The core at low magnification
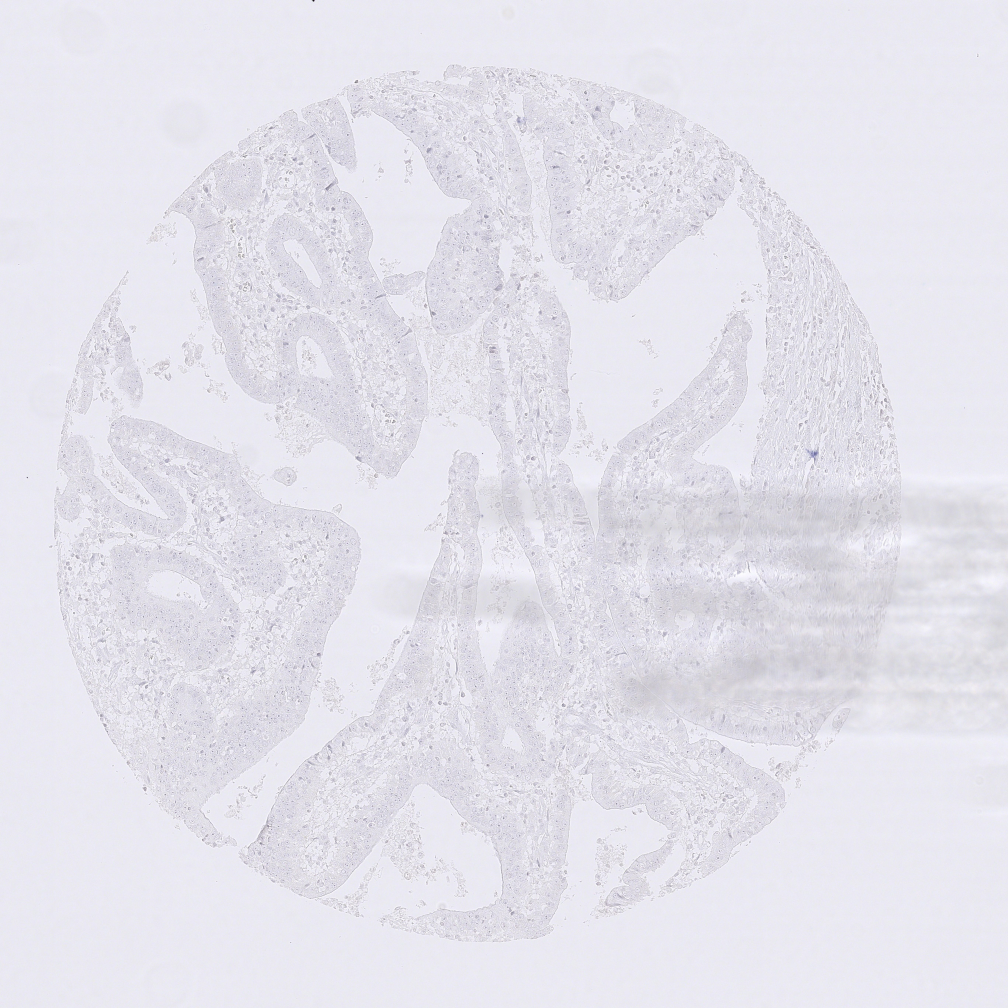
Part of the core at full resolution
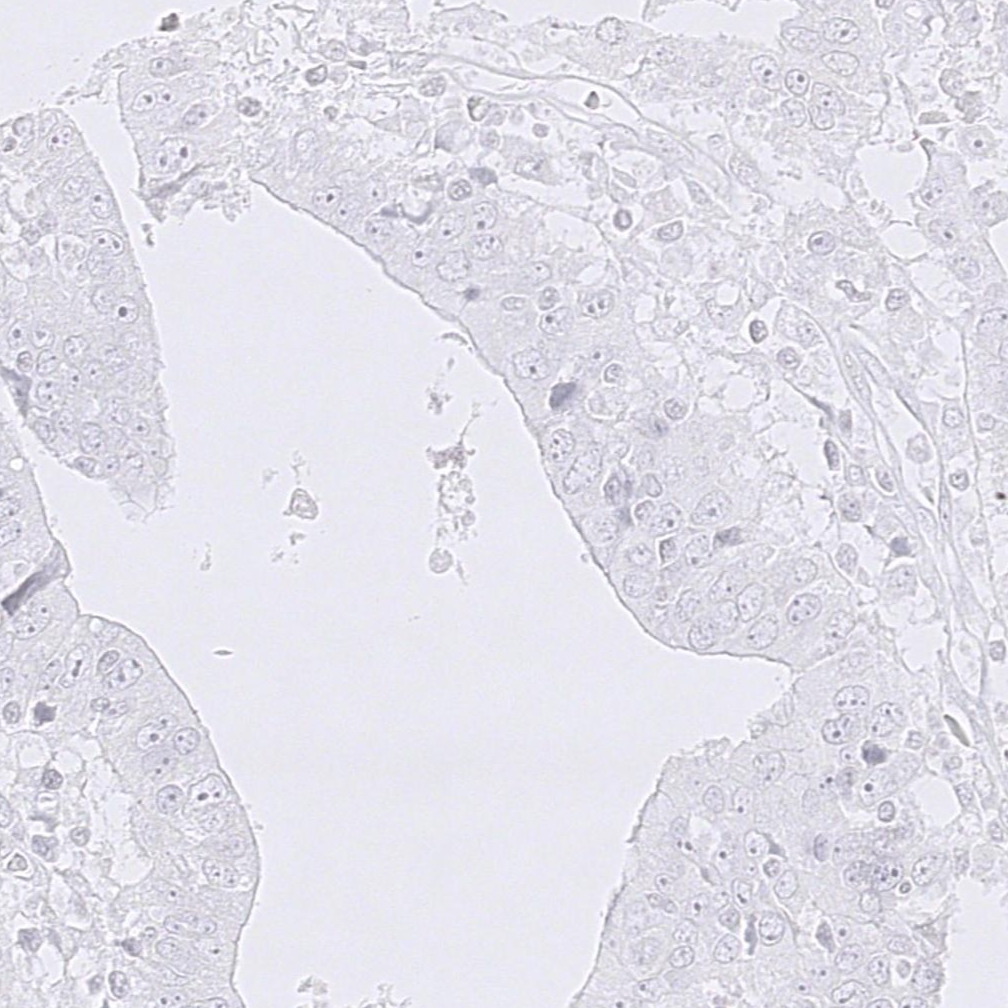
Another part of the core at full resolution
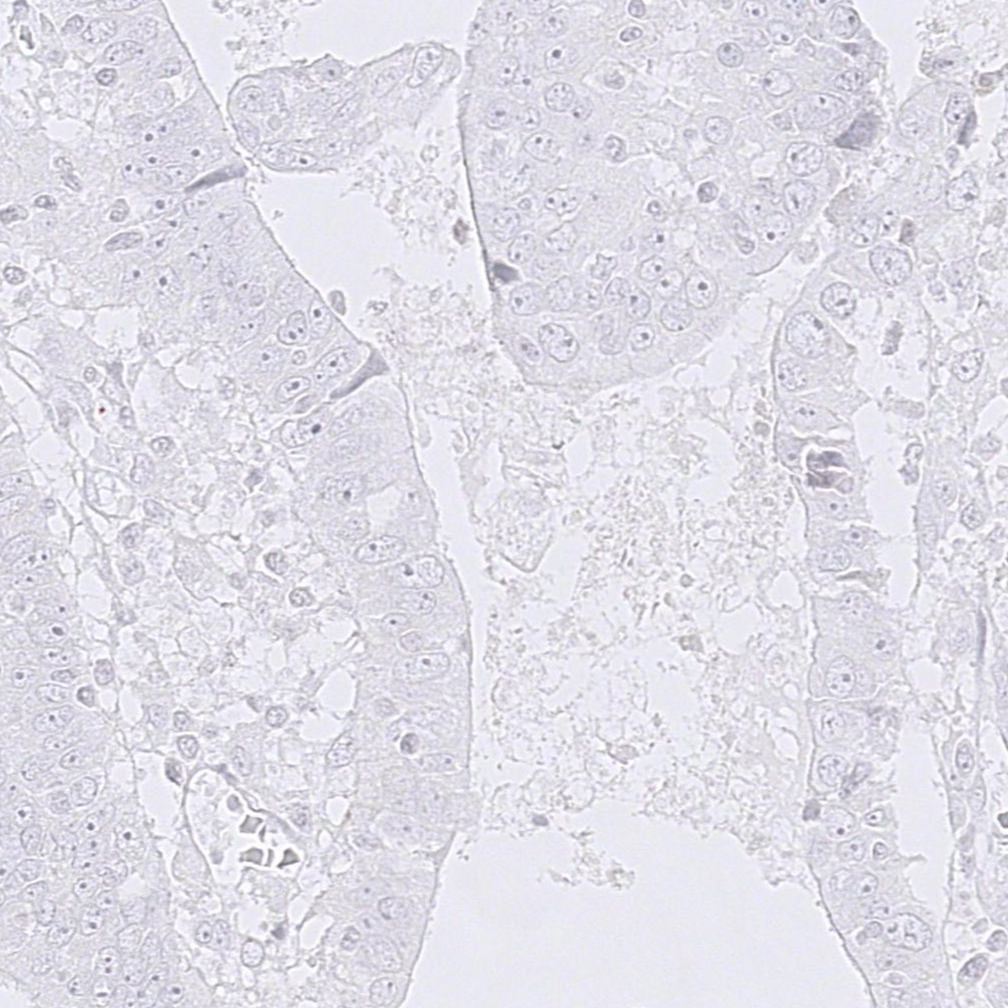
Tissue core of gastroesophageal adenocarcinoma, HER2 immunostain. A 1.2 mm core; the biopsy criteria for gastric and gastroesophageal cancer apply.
{"her2_ihc_score": "0", "interpretation": "negative"}